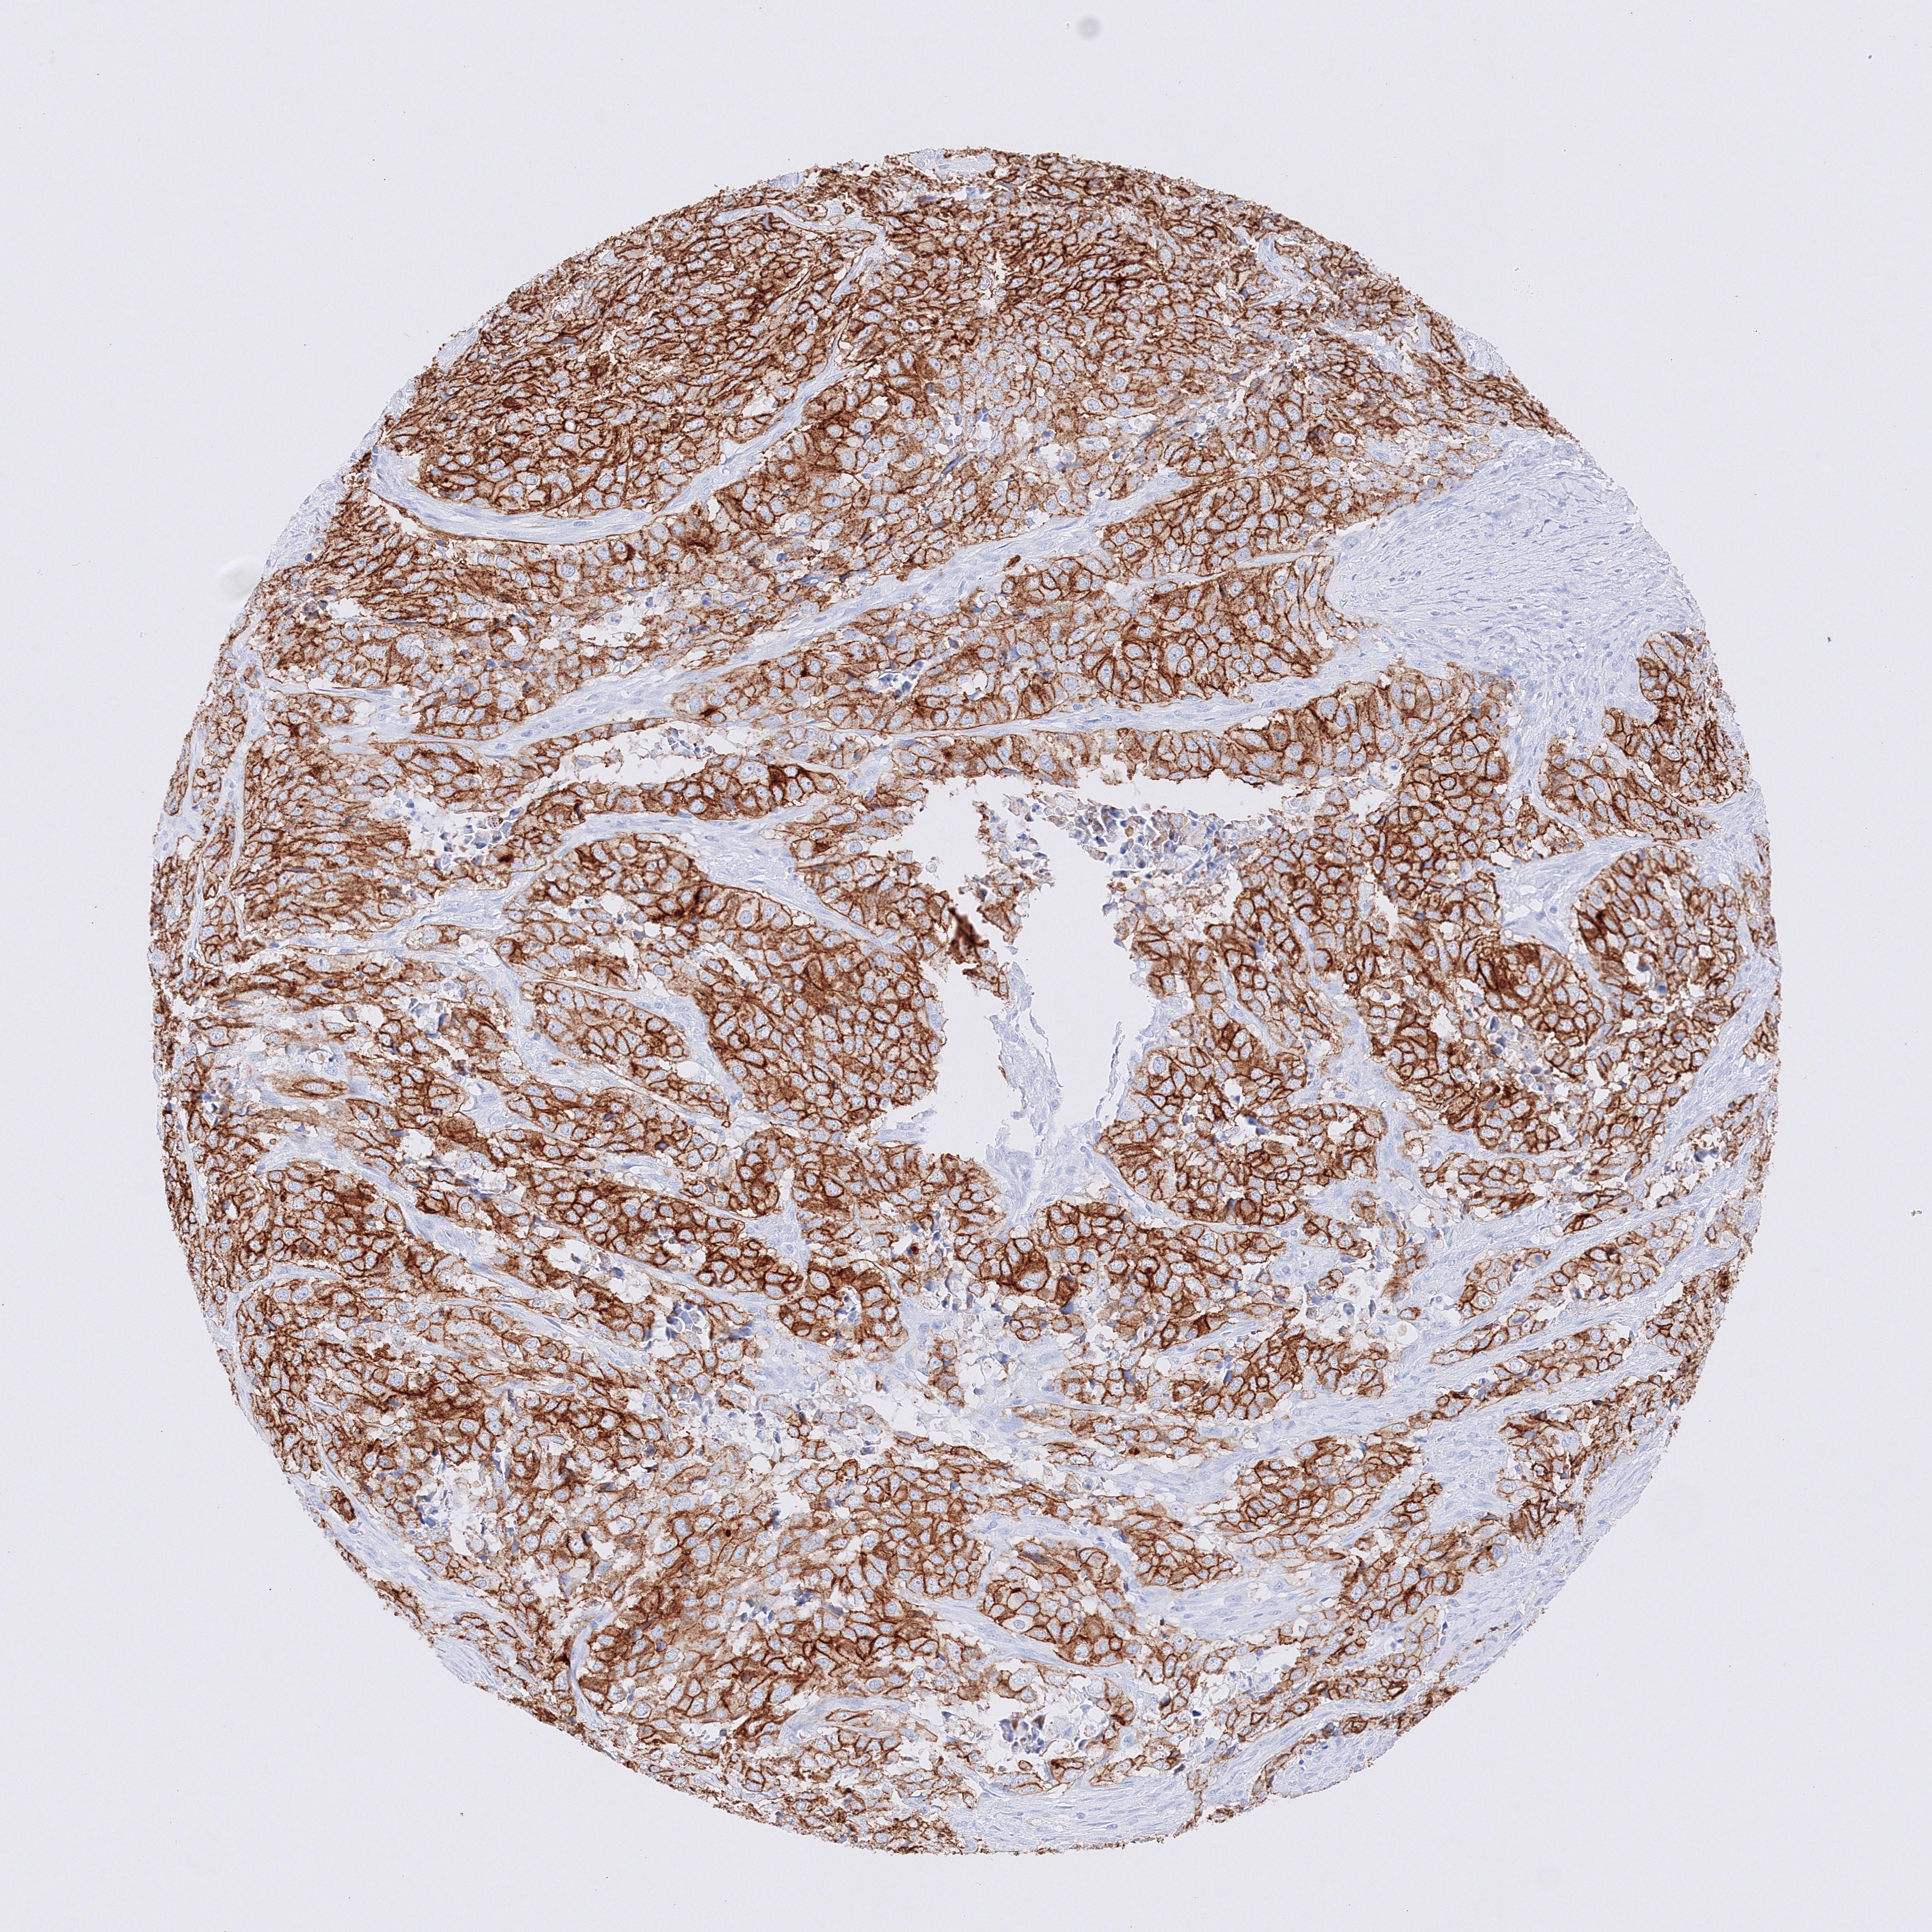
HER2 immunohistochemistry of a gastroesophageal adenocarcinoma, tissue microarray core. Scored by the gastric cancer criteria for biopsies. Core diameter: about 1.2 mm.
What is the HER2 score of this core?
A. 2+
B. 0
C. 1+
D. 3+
D. 3+